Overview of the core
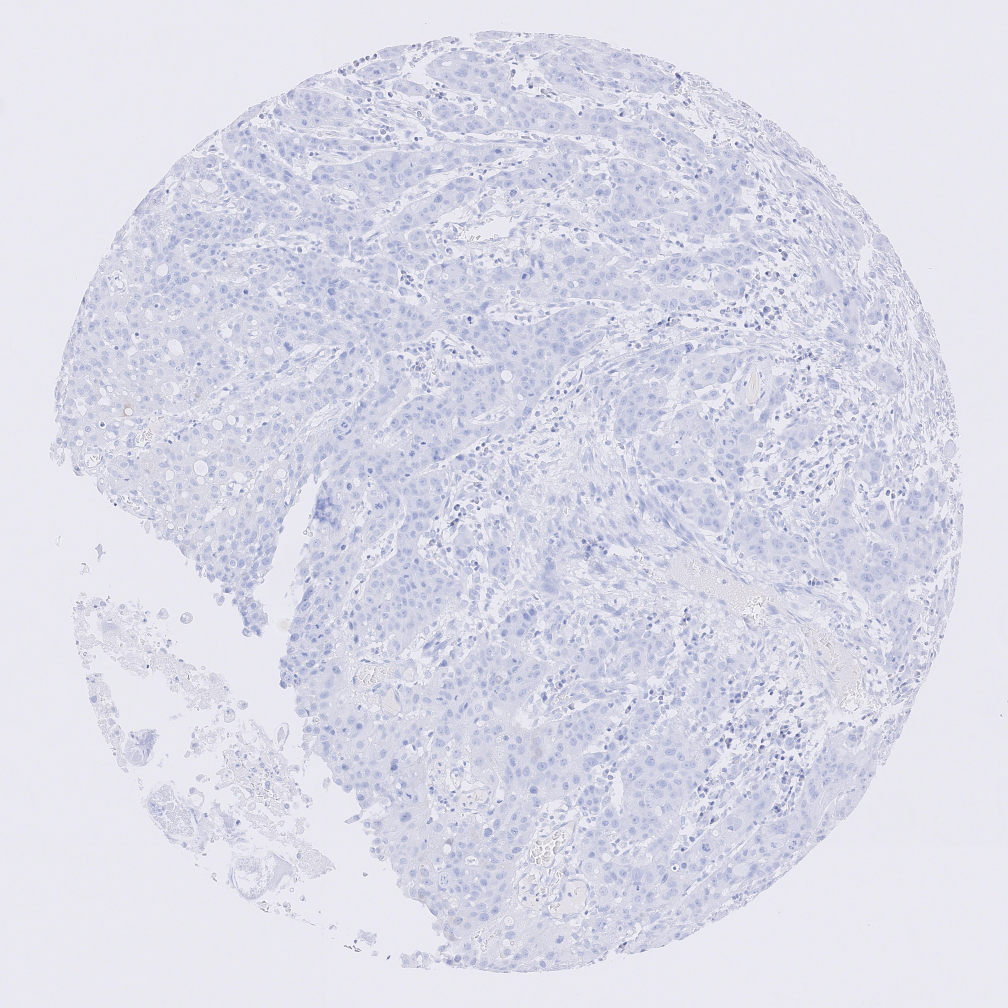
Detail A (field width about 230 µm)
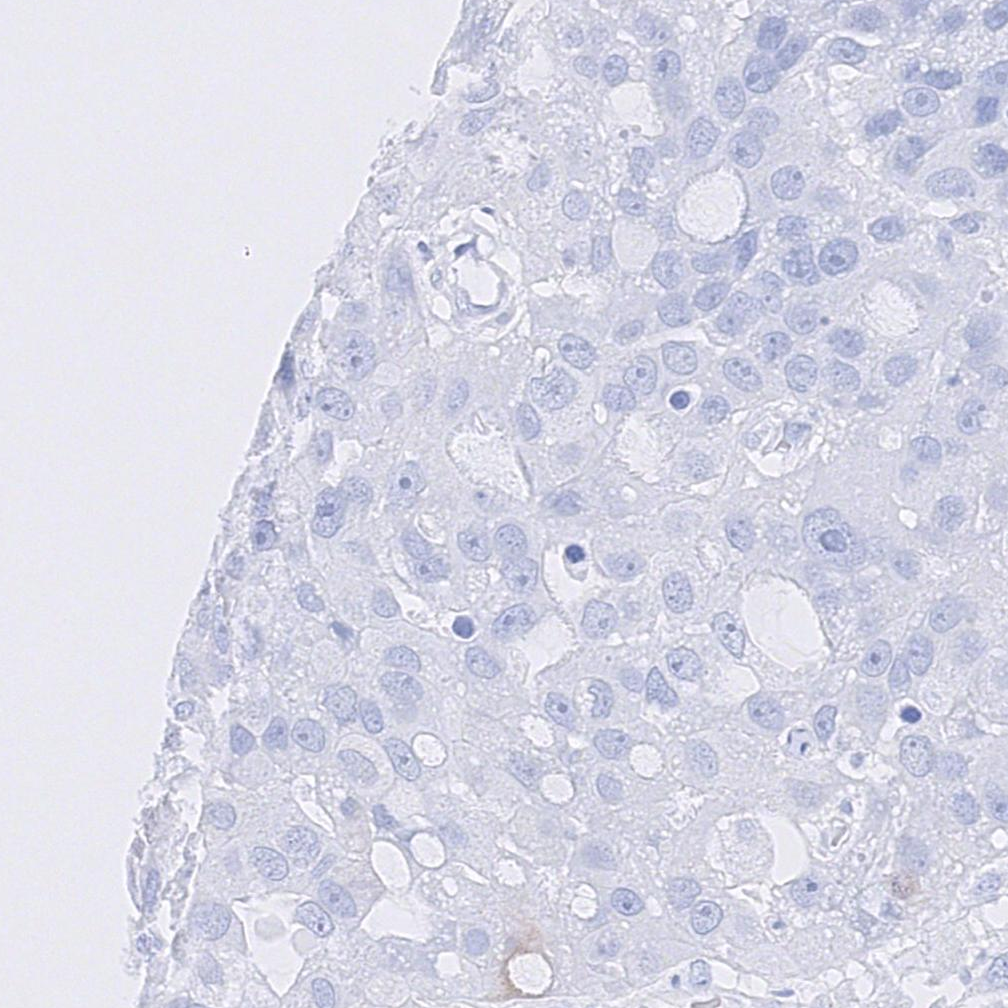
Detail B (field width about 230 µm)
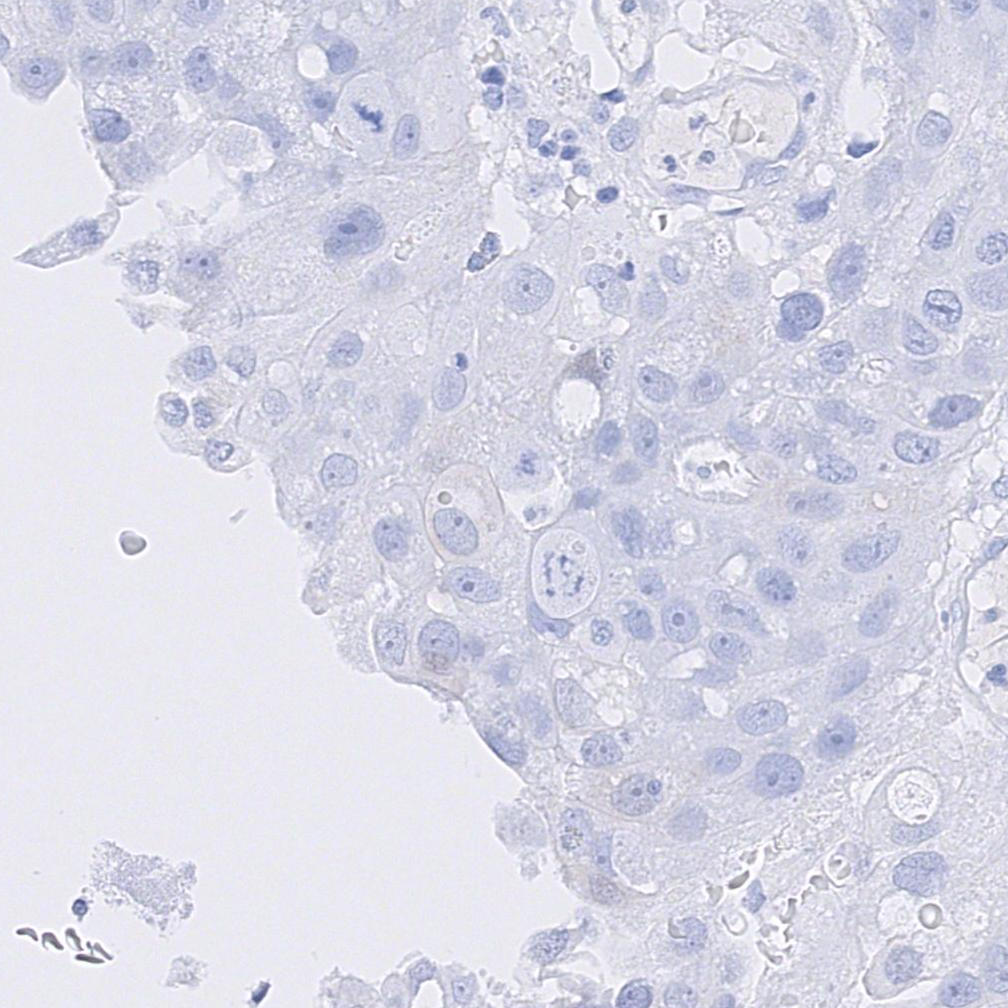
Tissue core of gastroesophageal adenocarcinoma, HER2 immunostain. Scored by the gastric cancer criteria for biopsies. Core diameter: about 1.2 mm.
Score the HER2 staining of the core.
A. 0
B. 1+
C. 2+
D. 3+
A. 0